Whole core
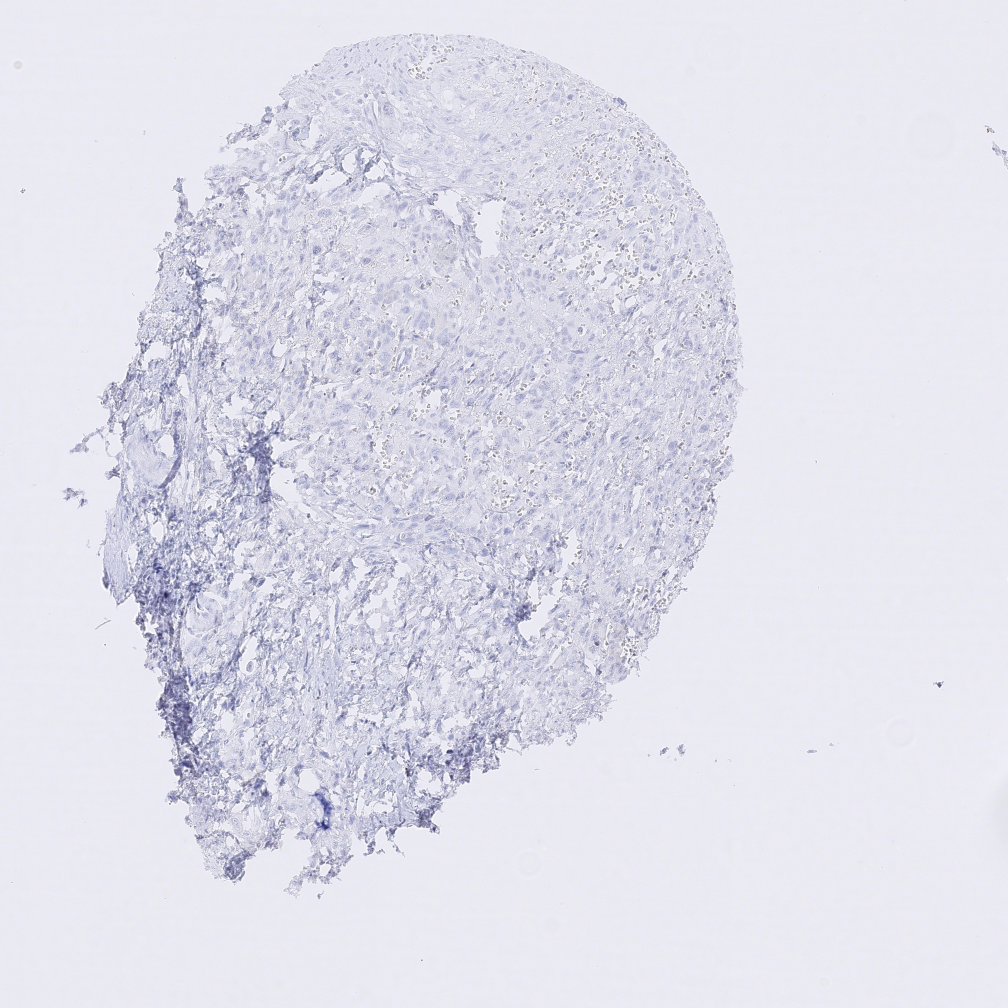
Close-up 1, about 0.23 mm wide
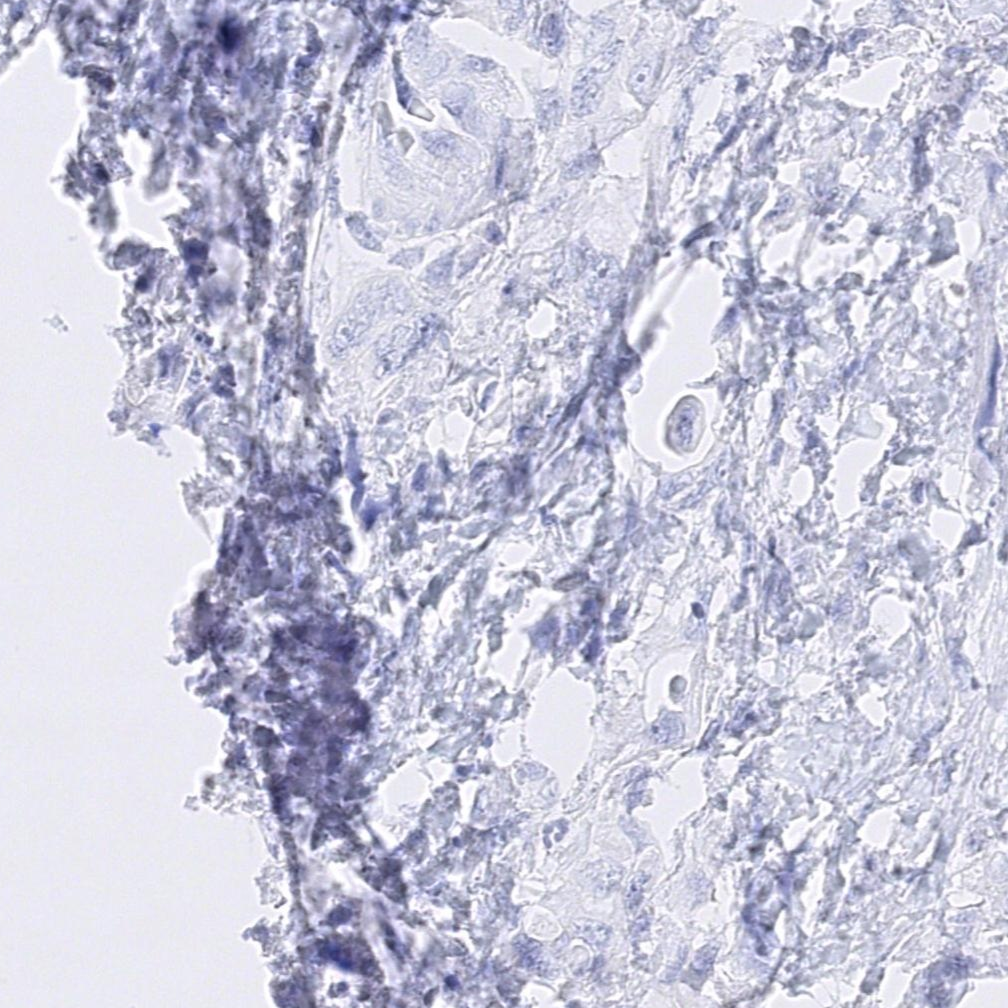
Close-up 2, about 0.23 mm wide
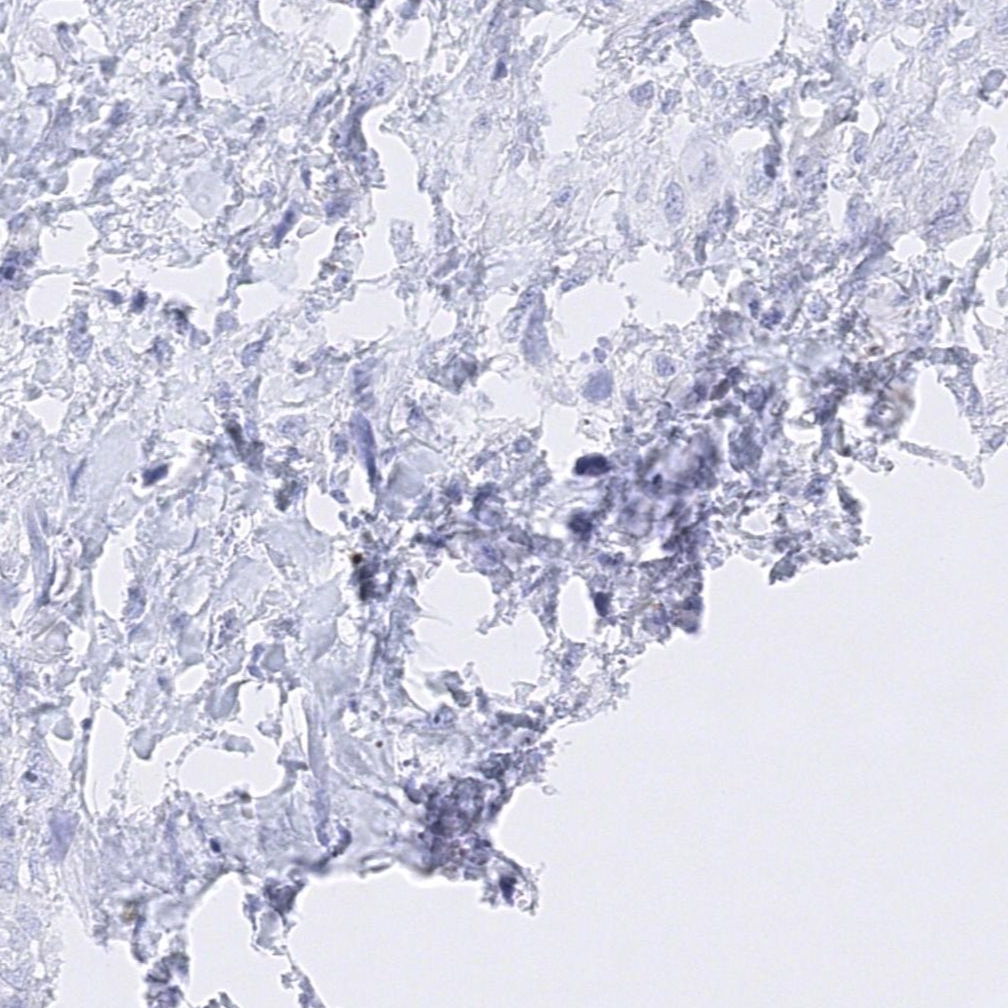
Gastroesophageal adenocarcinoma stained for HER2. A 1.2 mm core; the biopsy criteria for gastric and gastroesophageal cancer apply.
Score 0, which is negative.